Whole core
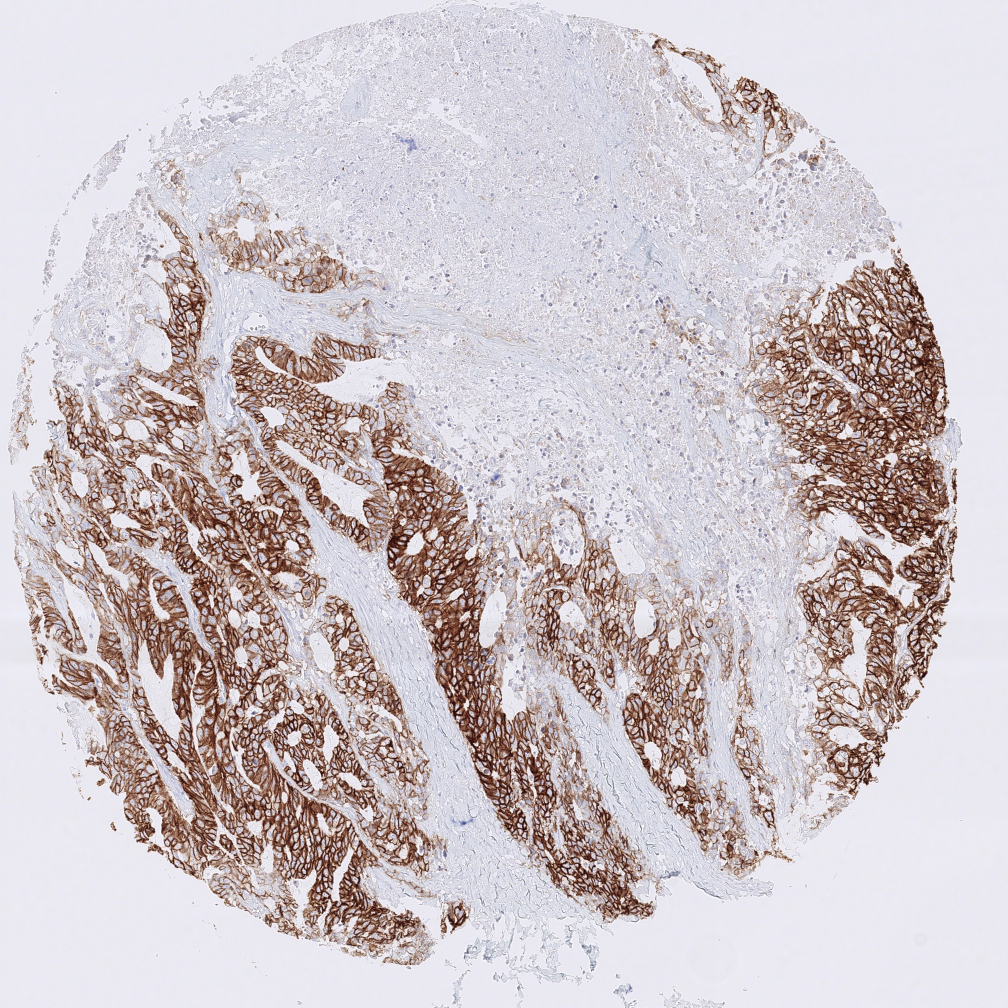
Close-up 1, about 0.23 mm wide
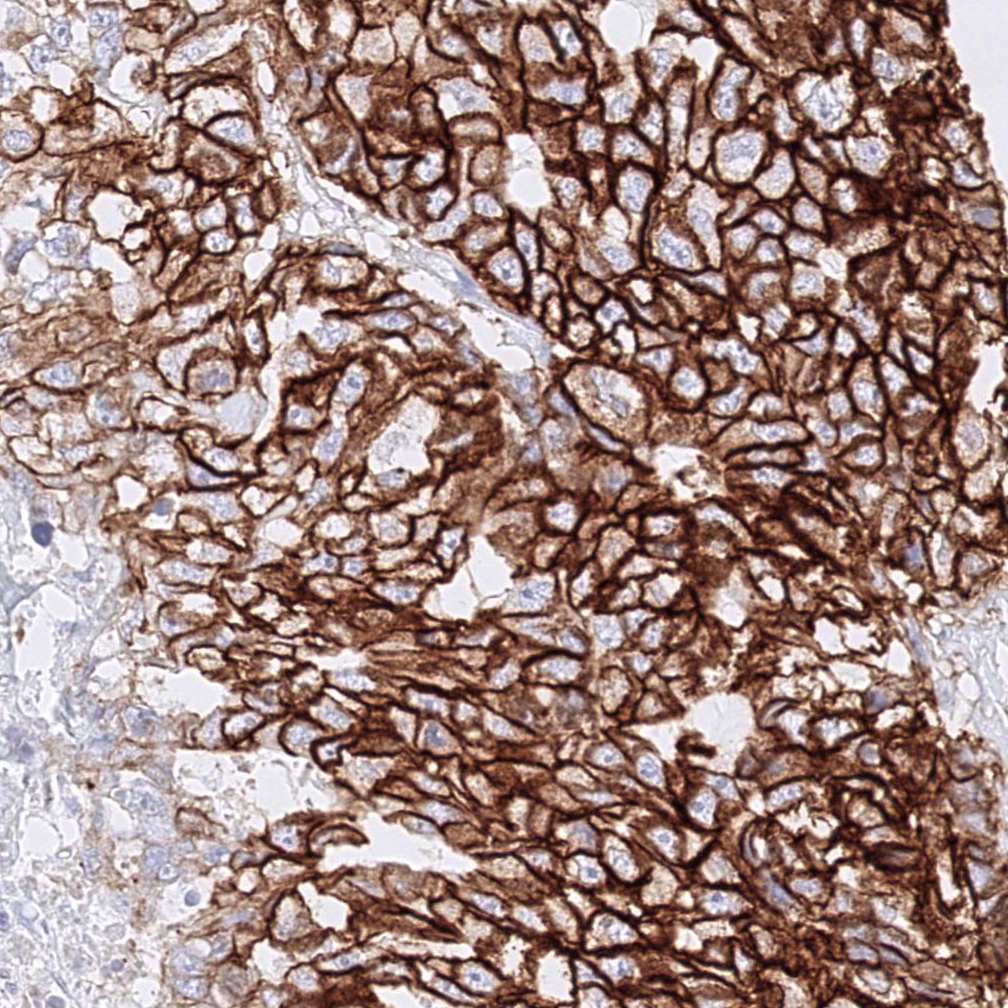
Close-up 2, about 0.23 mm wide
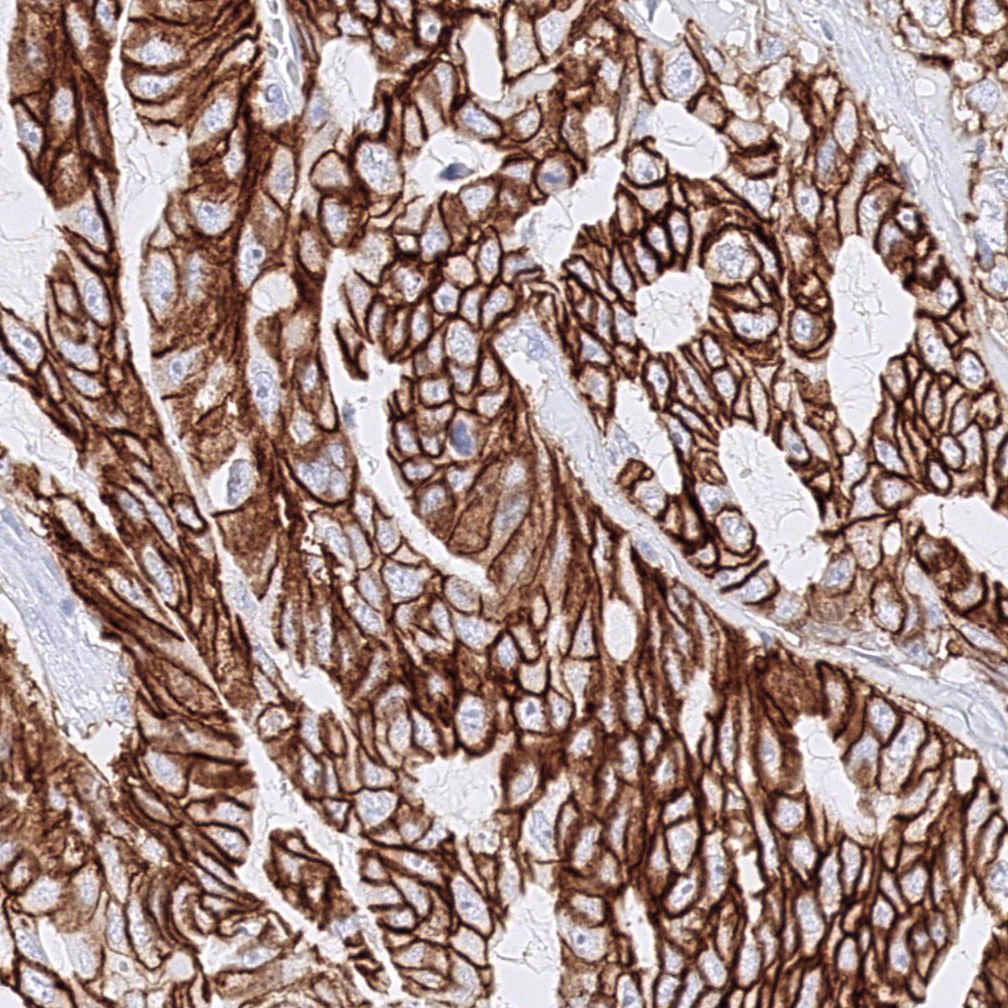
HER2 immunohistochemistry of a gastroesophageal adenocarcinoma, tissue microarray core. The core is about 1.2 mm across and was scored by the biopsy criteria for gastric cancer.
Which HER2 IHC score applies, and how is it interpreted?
HER2 IHC score 3+, defined as a cluster of 5 or more tumor cells with strong membrane staining, complete, basolateral or lateral. The result is positive.